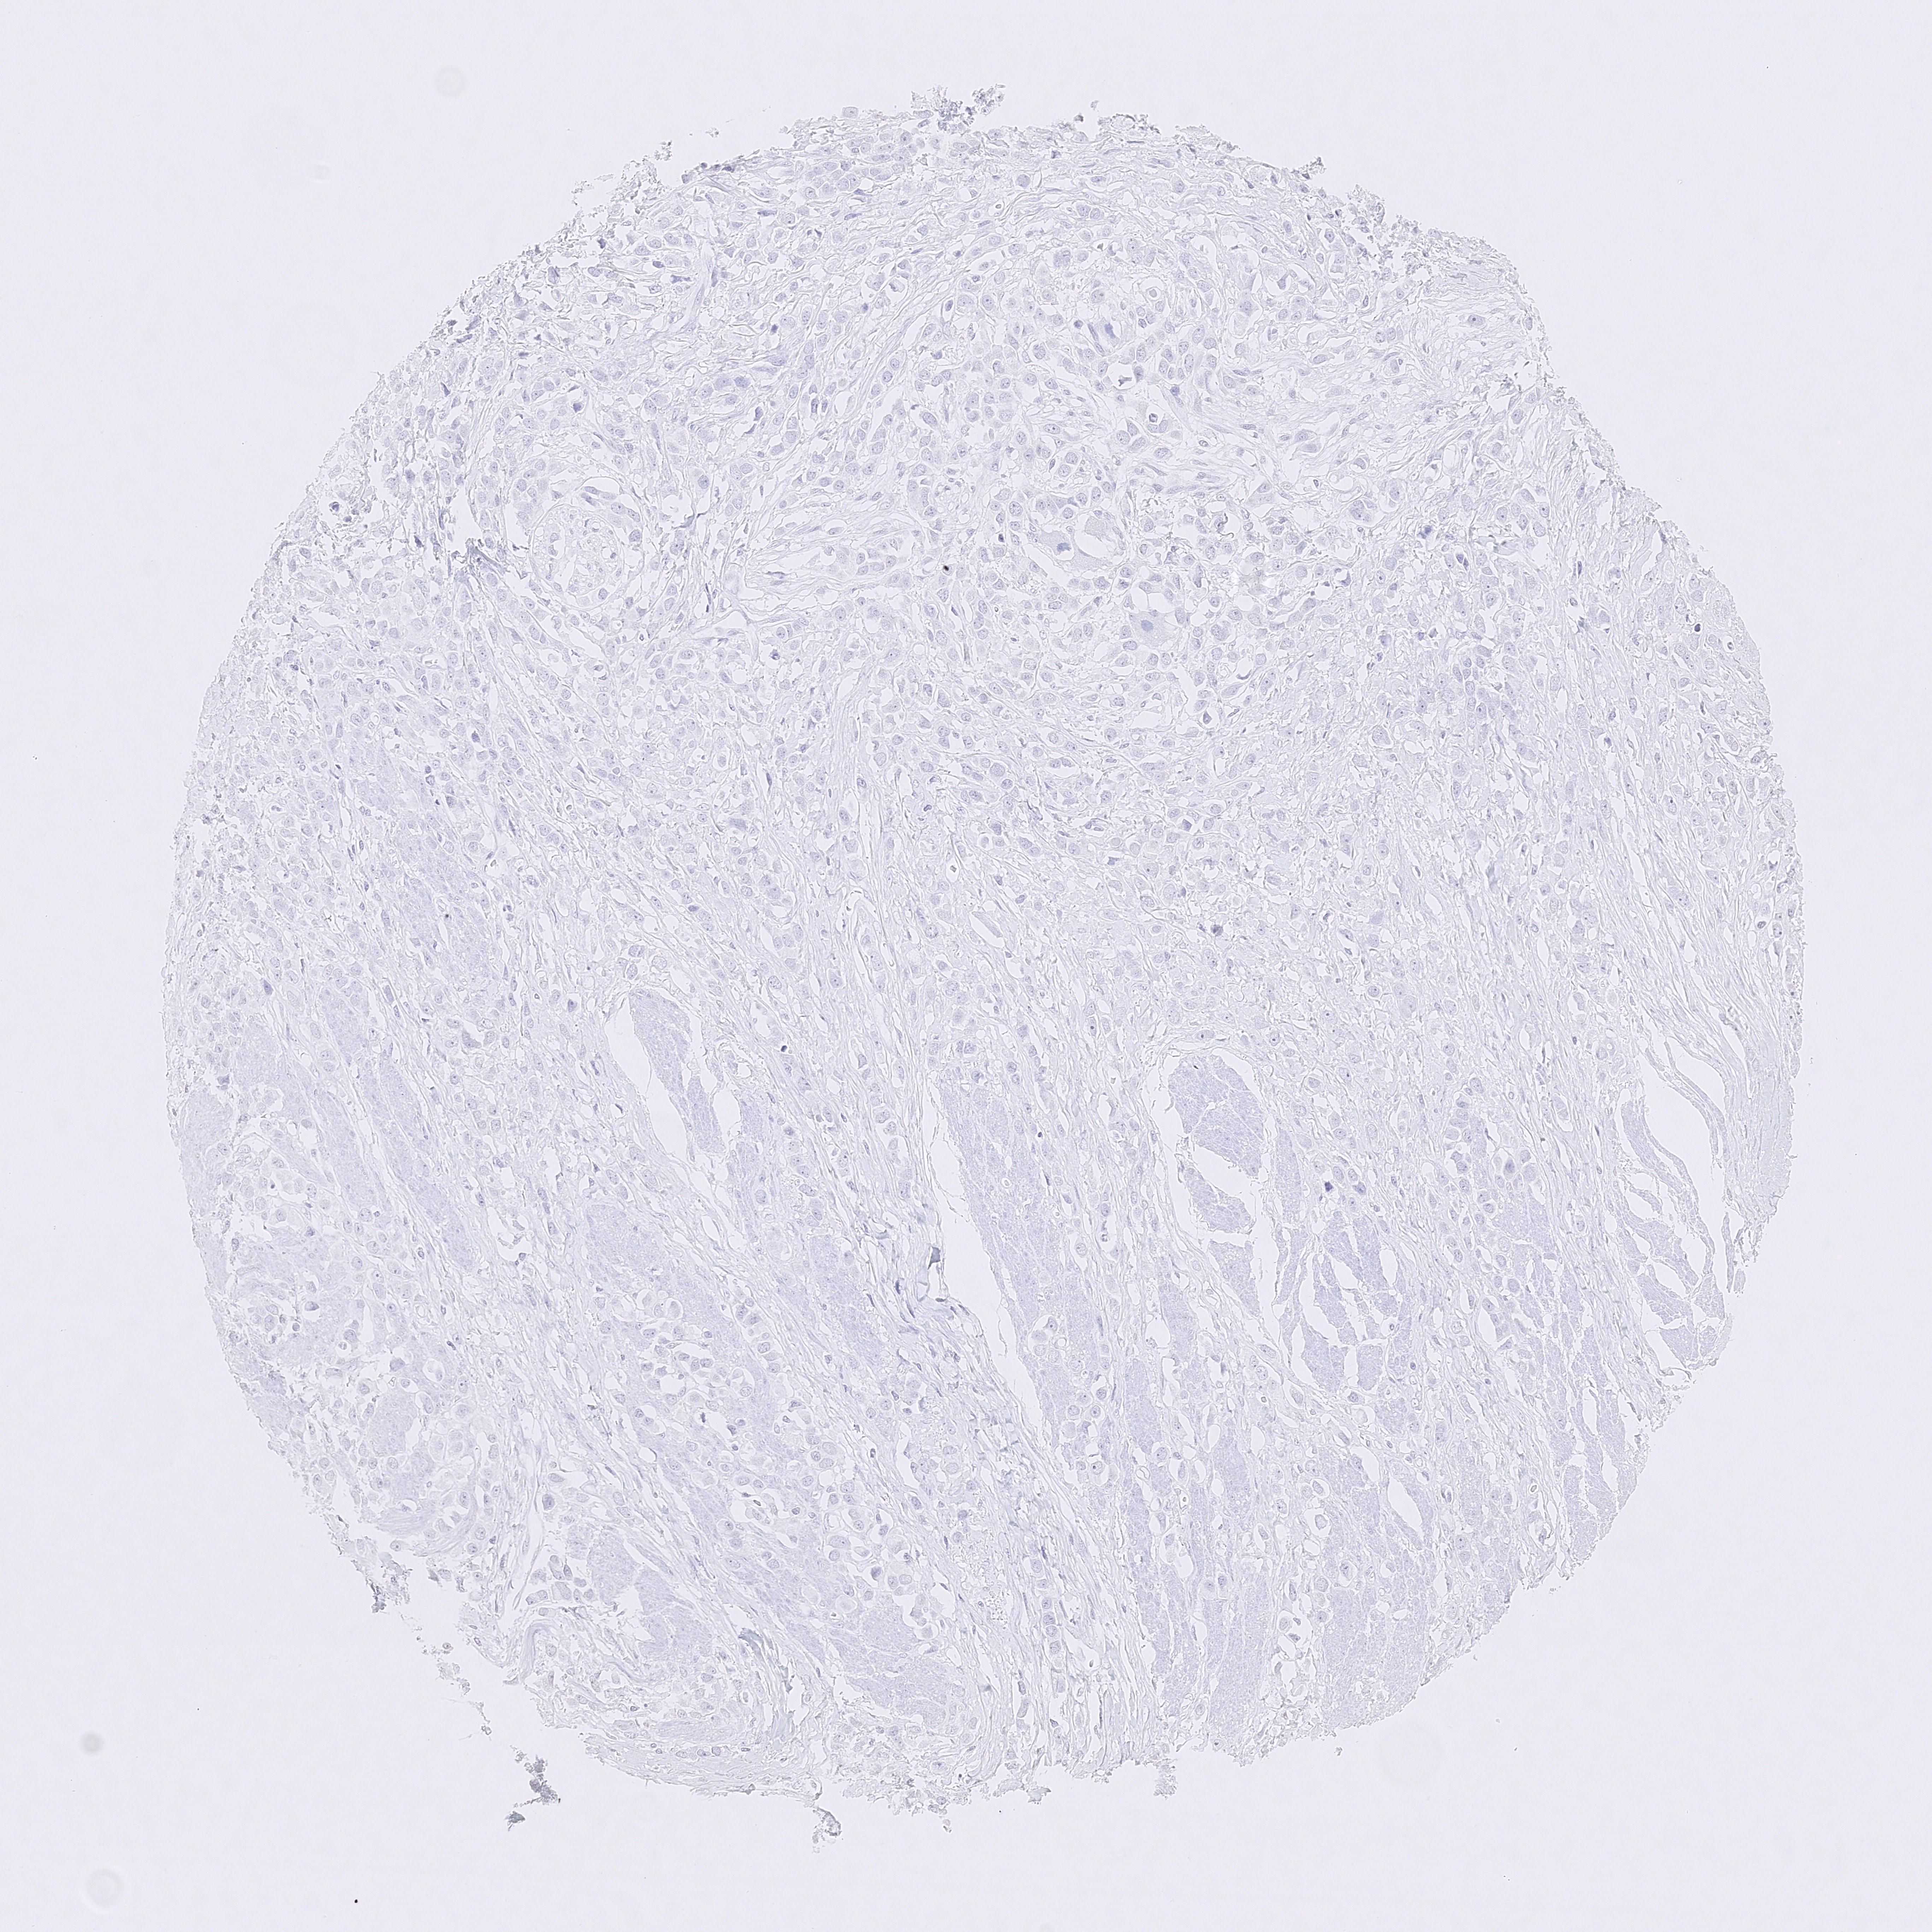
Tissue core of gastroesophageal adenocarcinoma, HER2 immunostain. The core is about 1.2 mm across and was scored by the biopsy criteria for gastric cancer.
HER2 IHC score: 0
Interpretation: negative